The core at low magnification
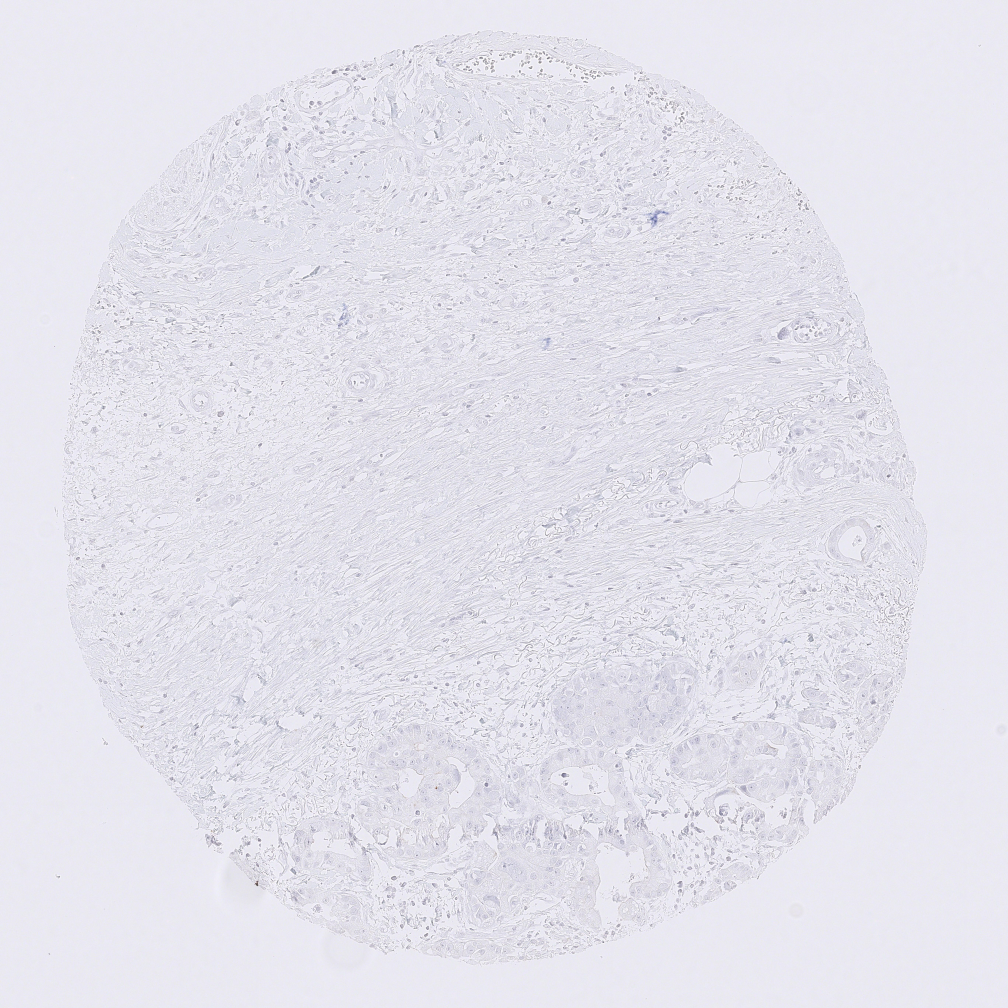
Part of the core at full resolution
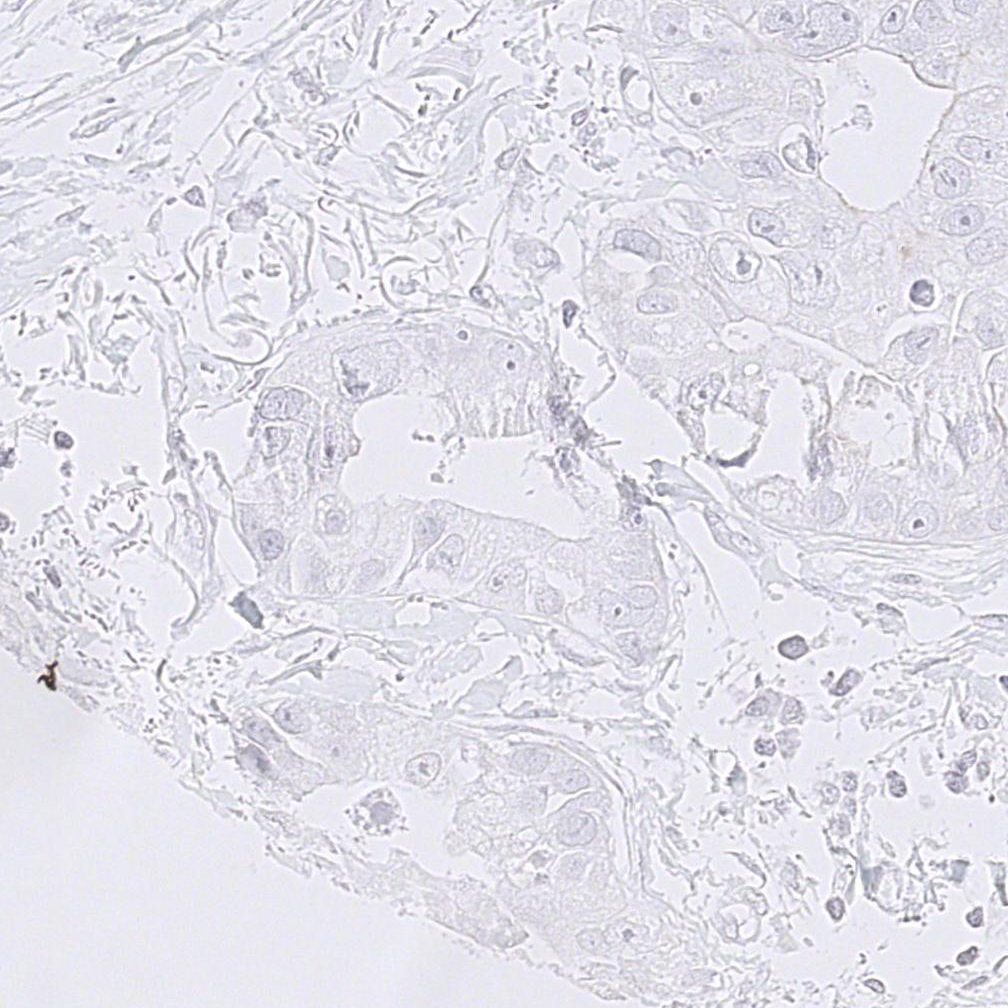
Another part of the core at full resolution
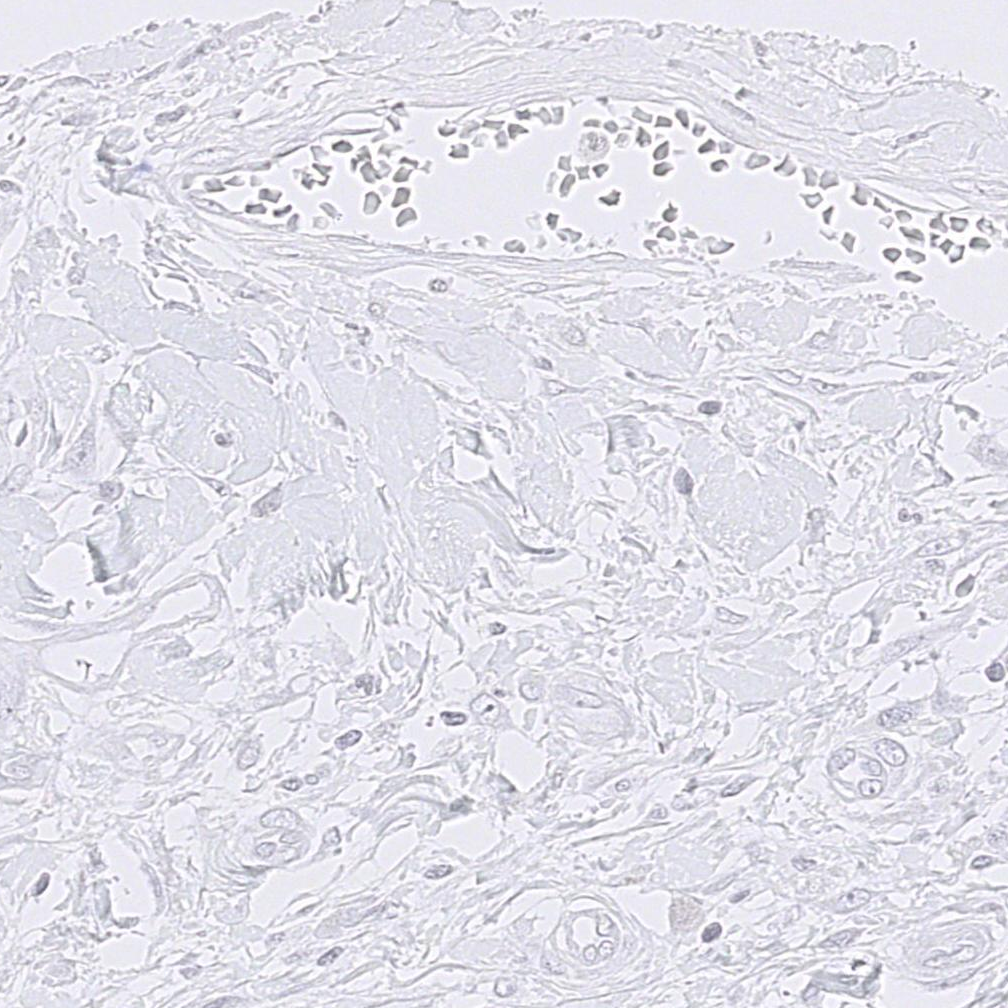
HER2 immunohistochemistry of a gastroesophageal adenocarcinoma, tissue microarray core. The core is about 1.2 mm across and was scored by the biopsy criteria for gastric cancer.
HER2 score 0, negative.